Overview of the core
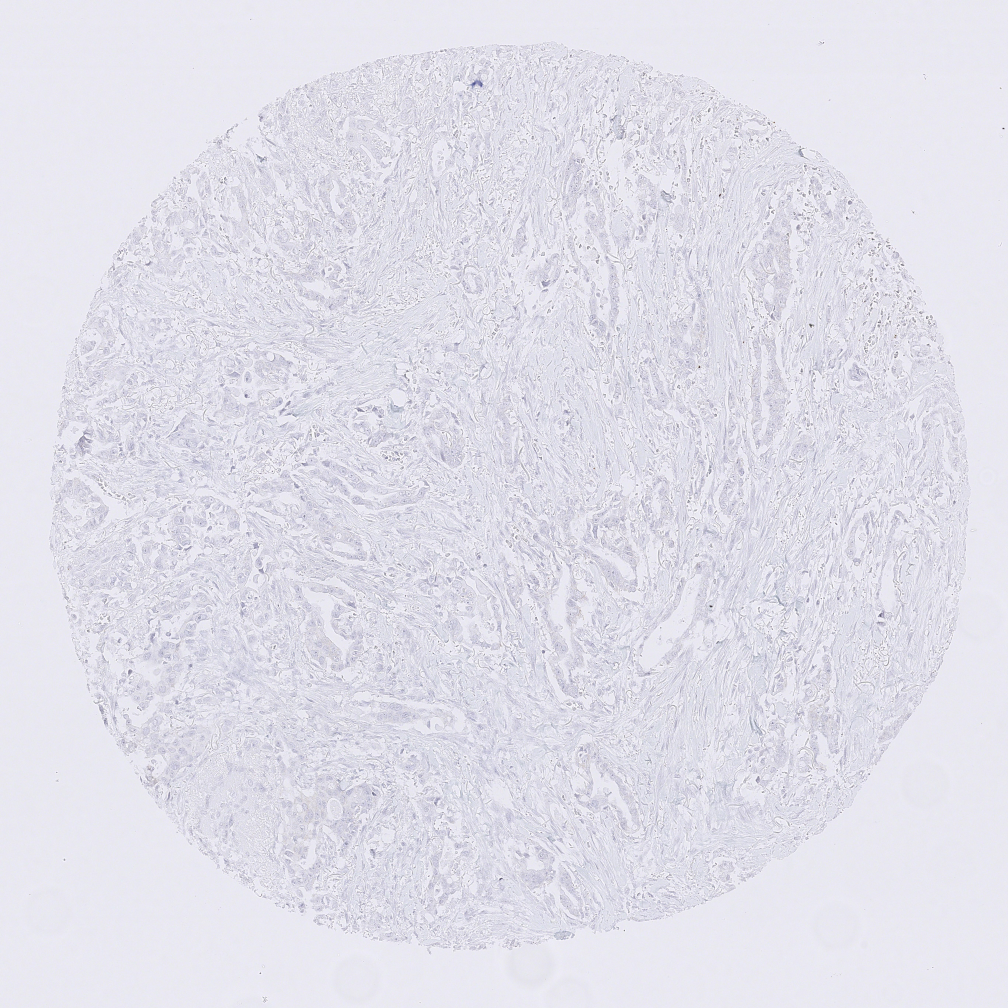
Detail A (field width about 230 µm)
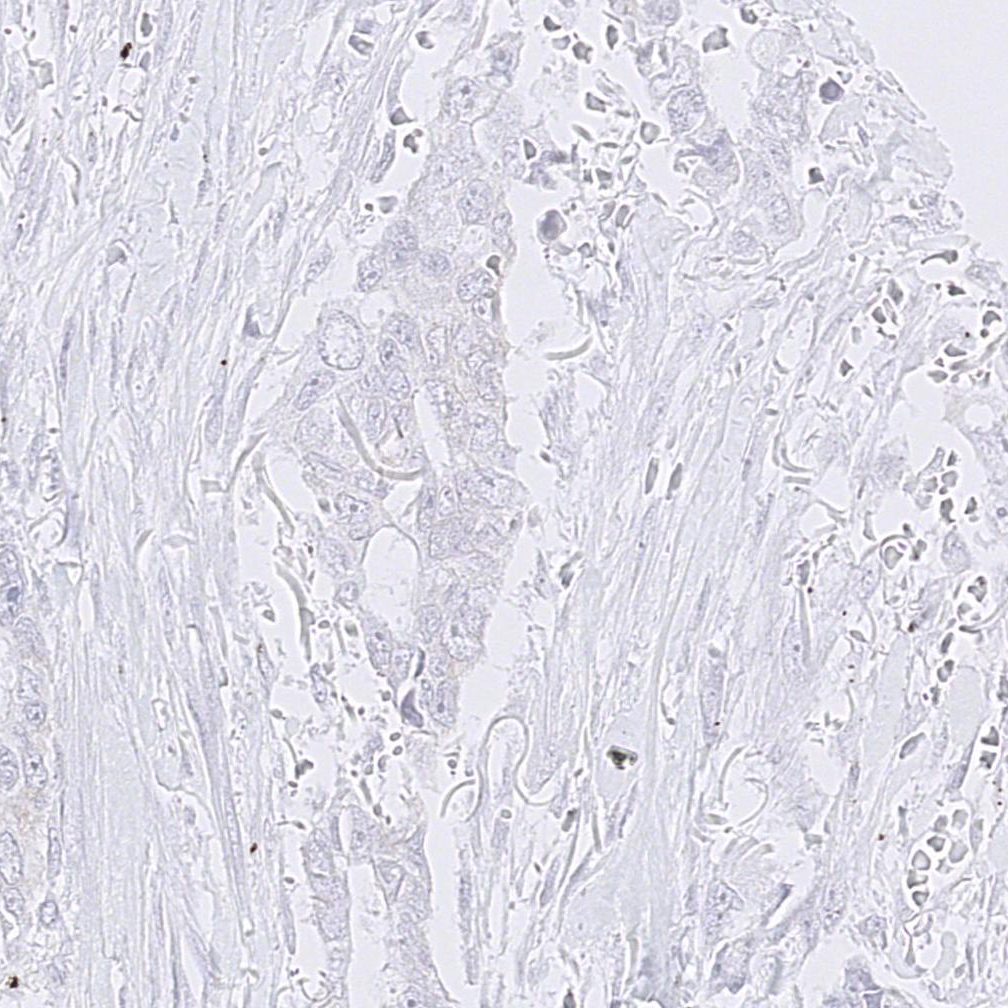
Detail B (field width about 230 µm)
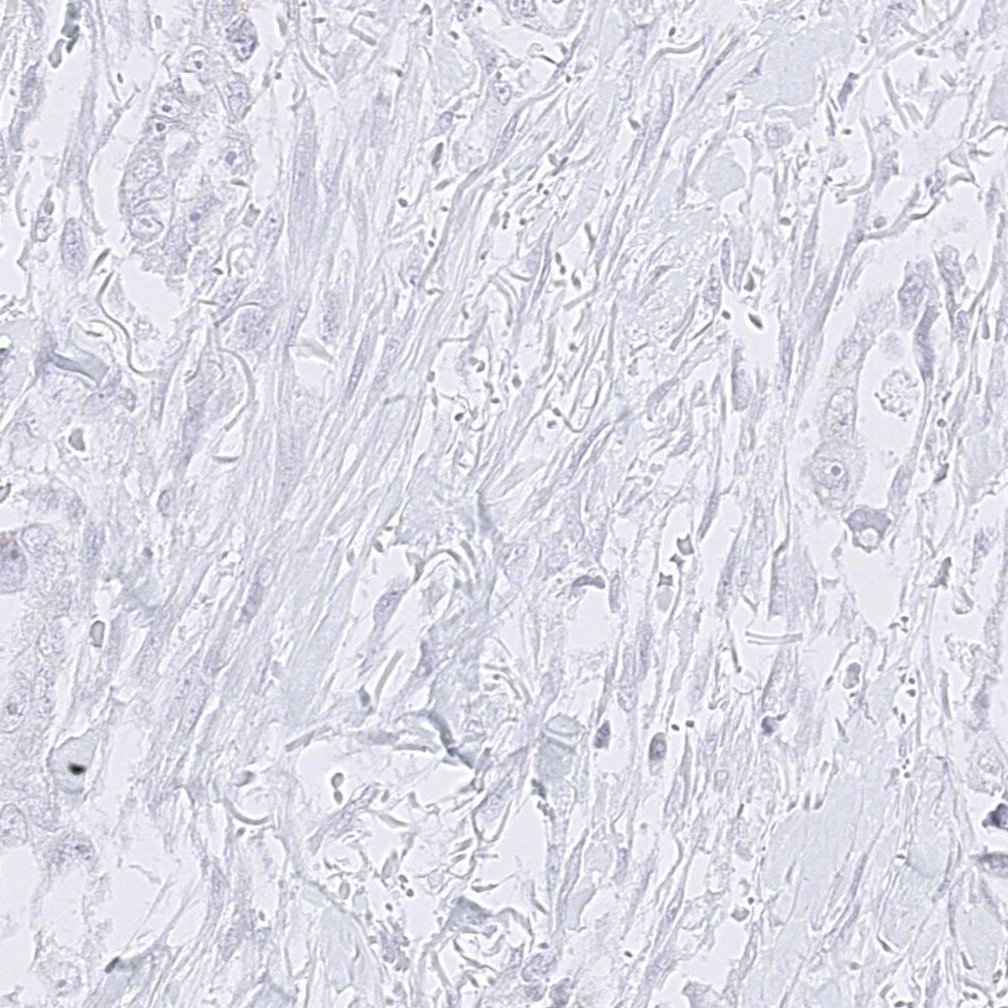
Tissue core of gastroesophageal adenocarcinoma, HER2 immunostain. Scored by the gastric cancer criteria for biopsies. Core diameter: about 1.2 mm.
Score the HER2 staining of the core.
HER2 score: 0, negative. This score means no group of 5 or more tumor cells with membrane staining.